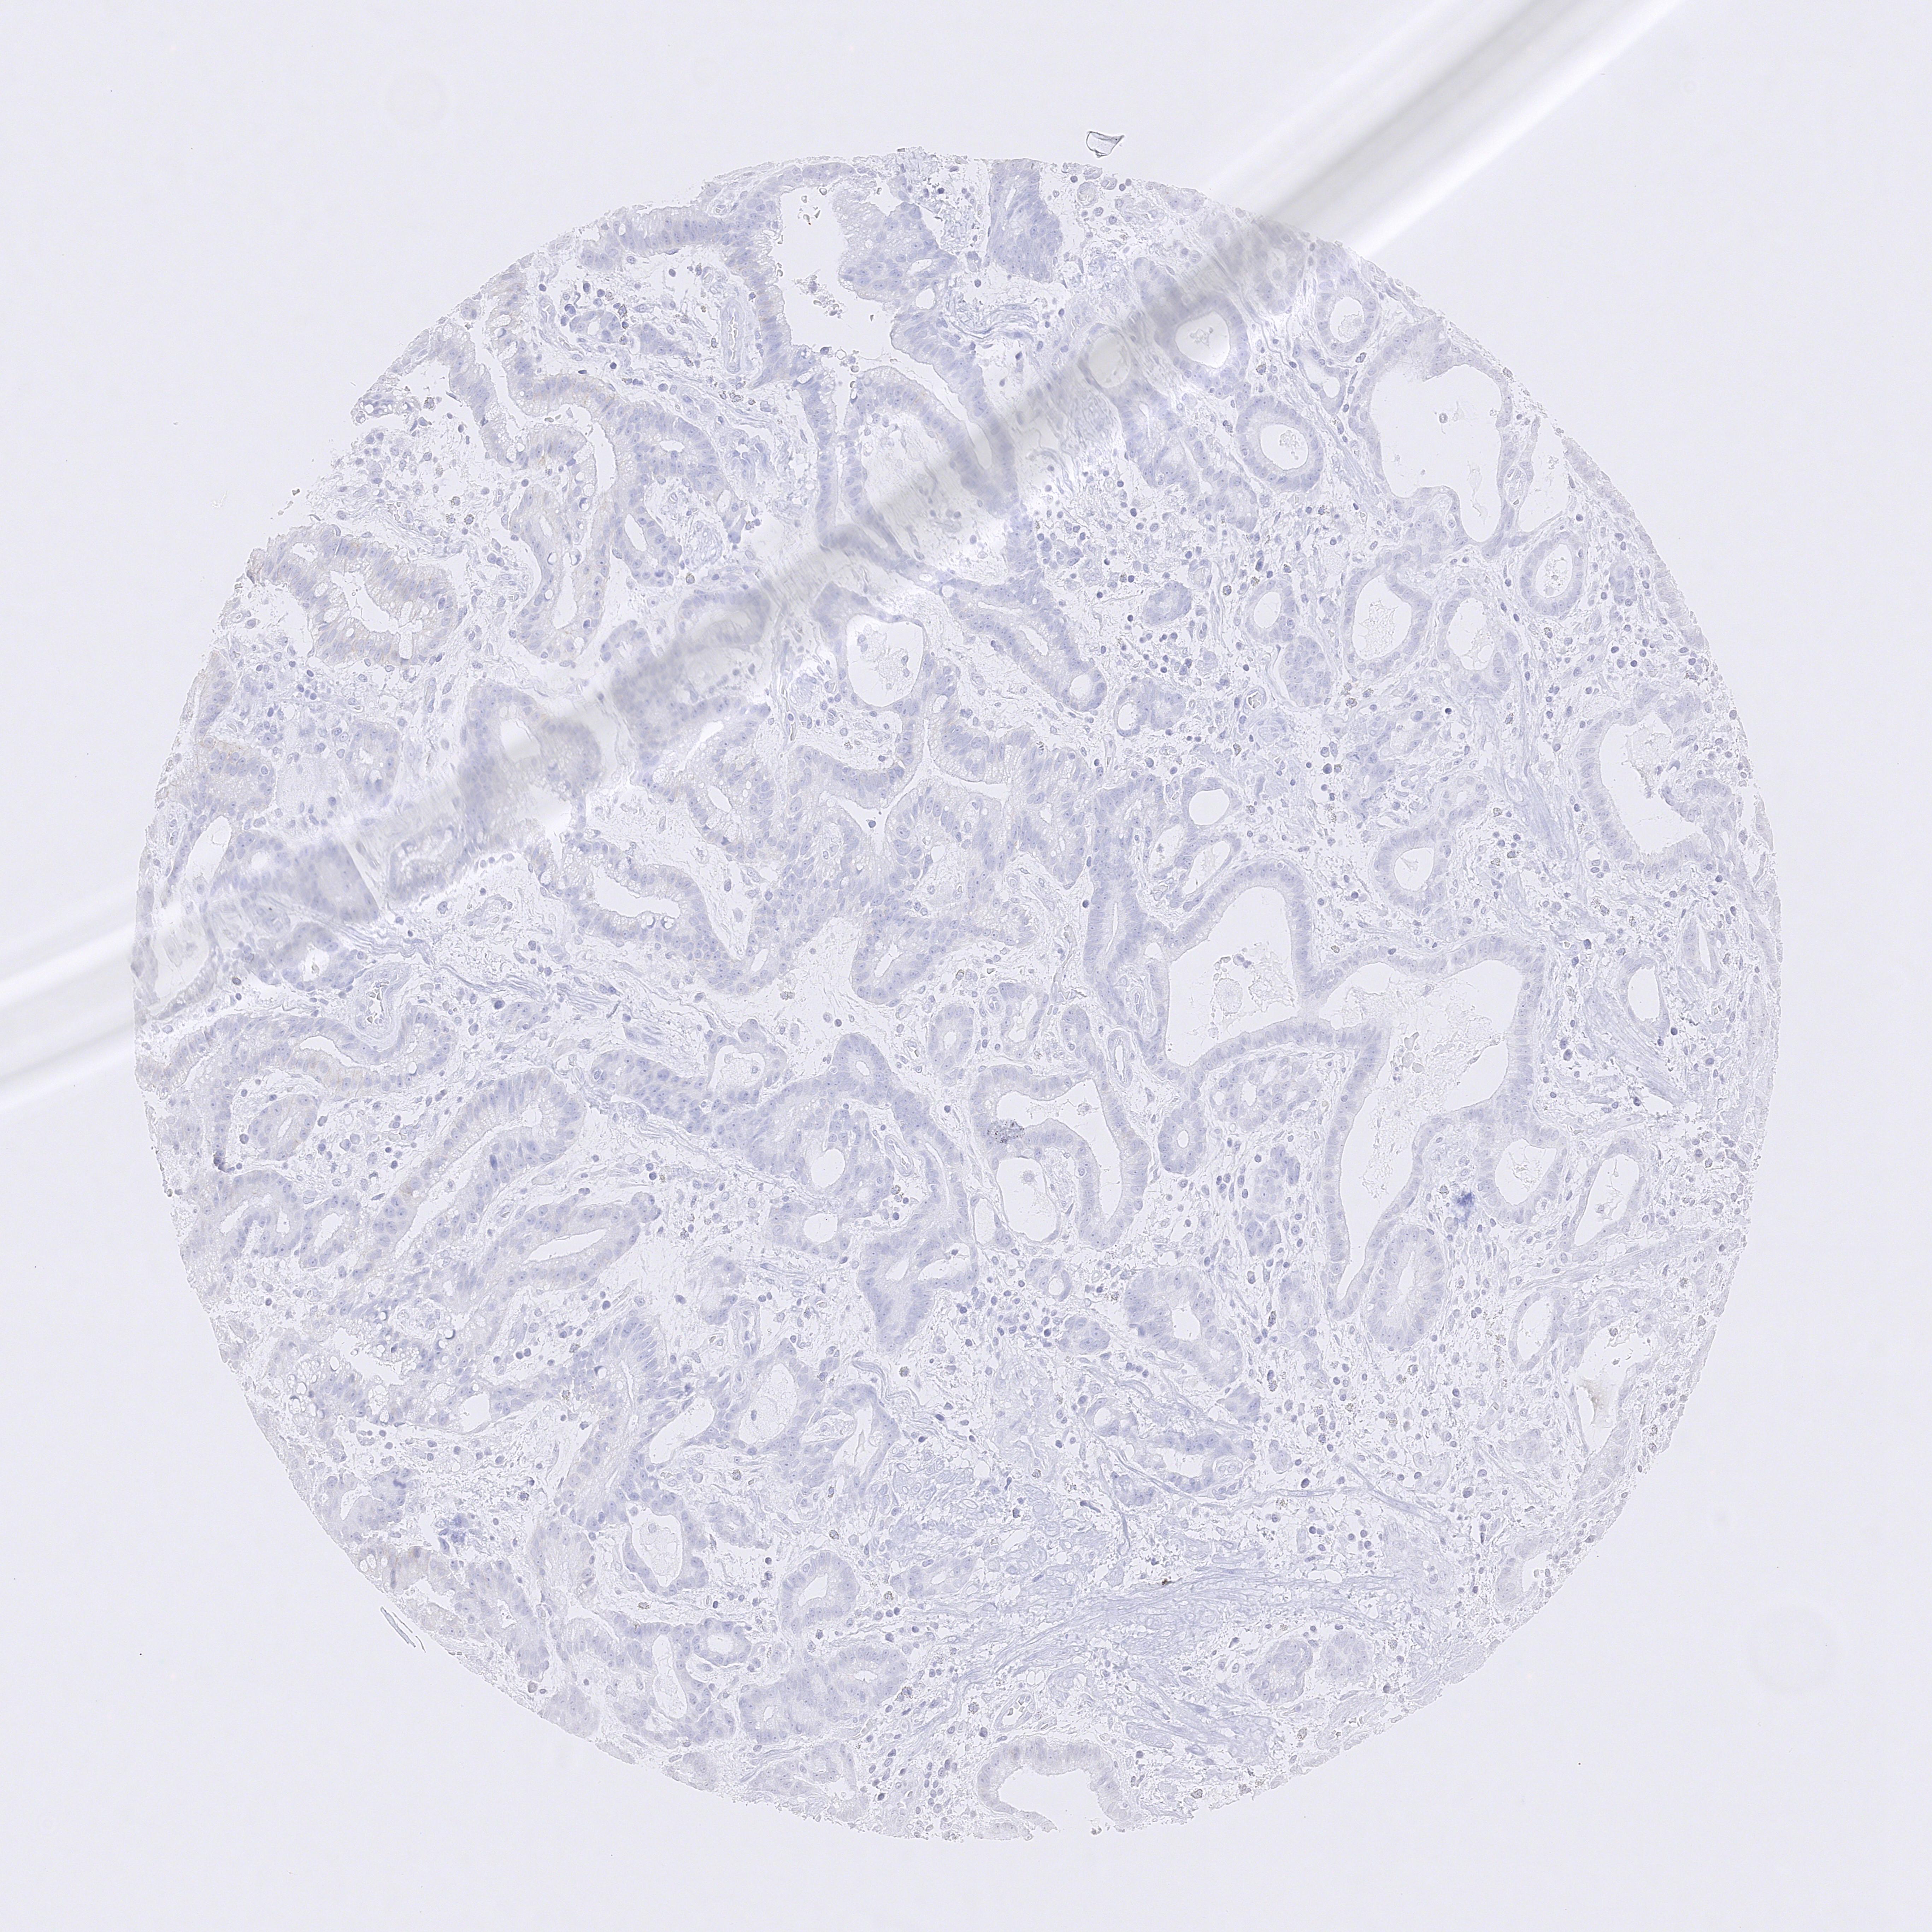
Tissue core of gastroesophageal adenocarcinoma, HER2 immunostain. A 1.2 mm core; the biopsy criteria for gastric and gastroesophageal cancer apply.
Negative for HER2 by immunohistochemistry (score 0).